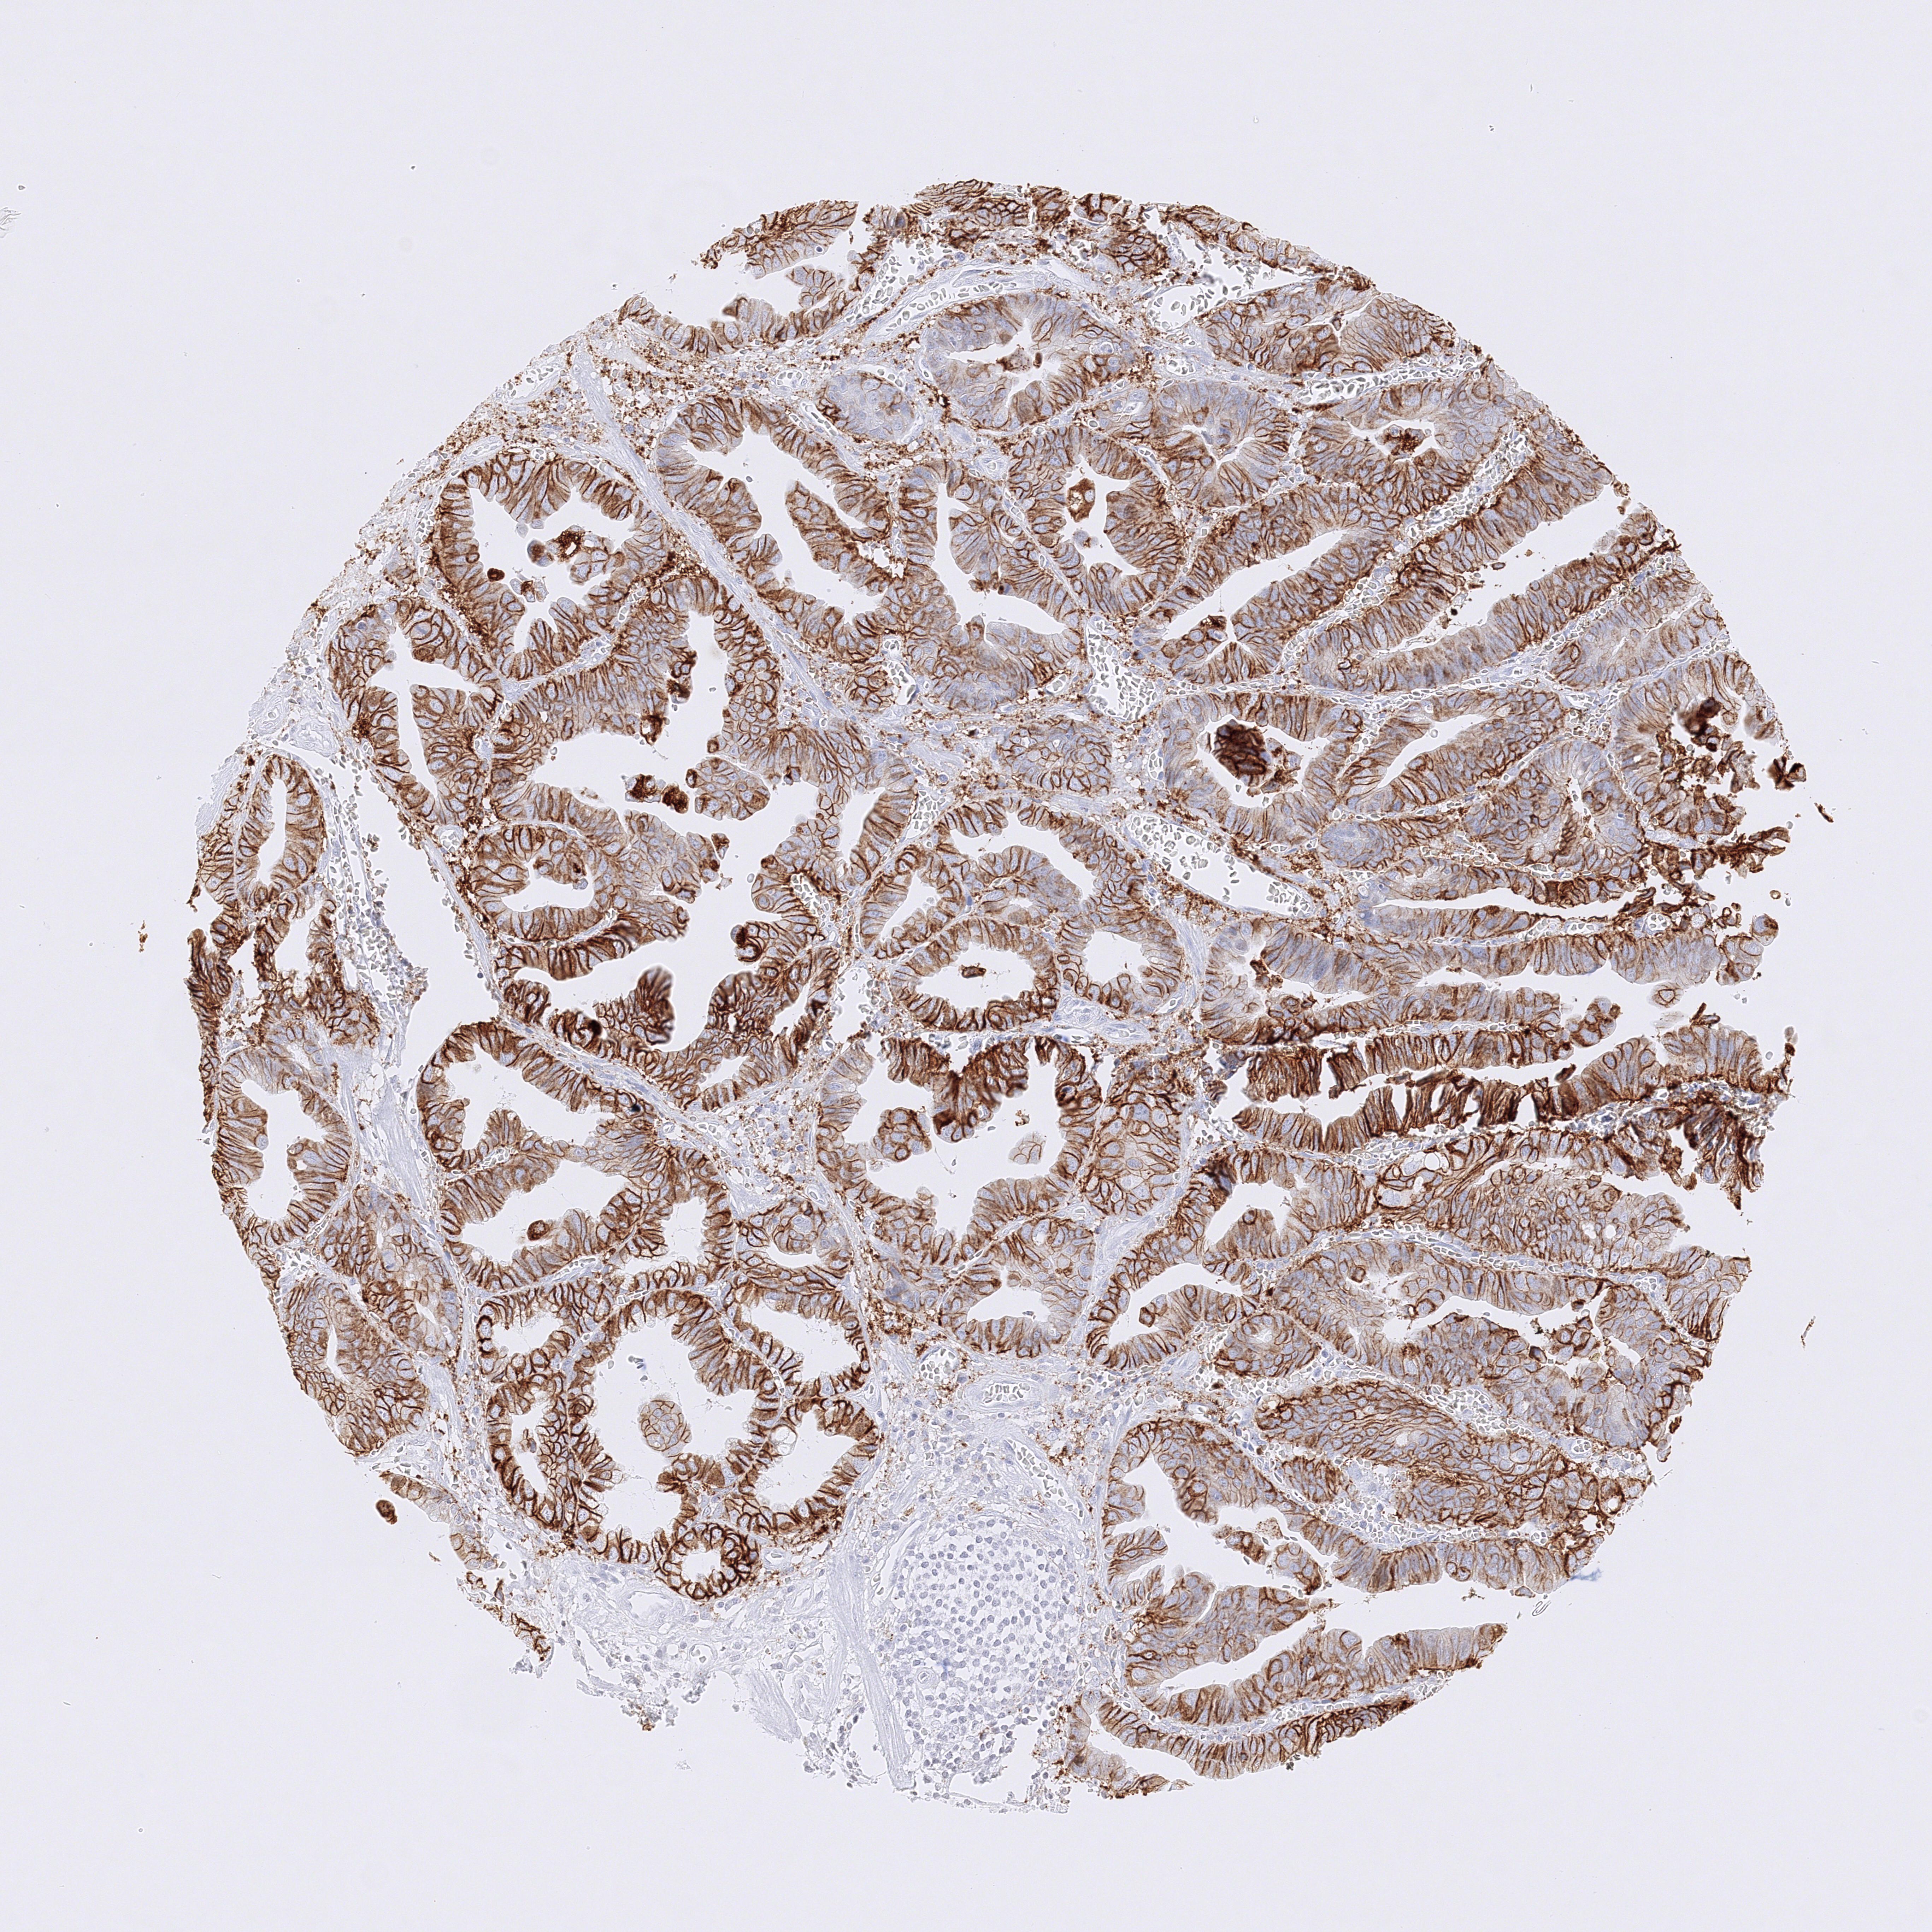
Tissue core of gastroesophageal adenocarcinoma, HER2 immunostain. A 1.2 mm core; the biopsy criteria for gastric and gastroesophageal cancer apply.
HER2 IHC score 3+, defined as a cluster of 5 or more tumor cells with strong membrane staining, complete, basolateral or lateral. The result is positive.